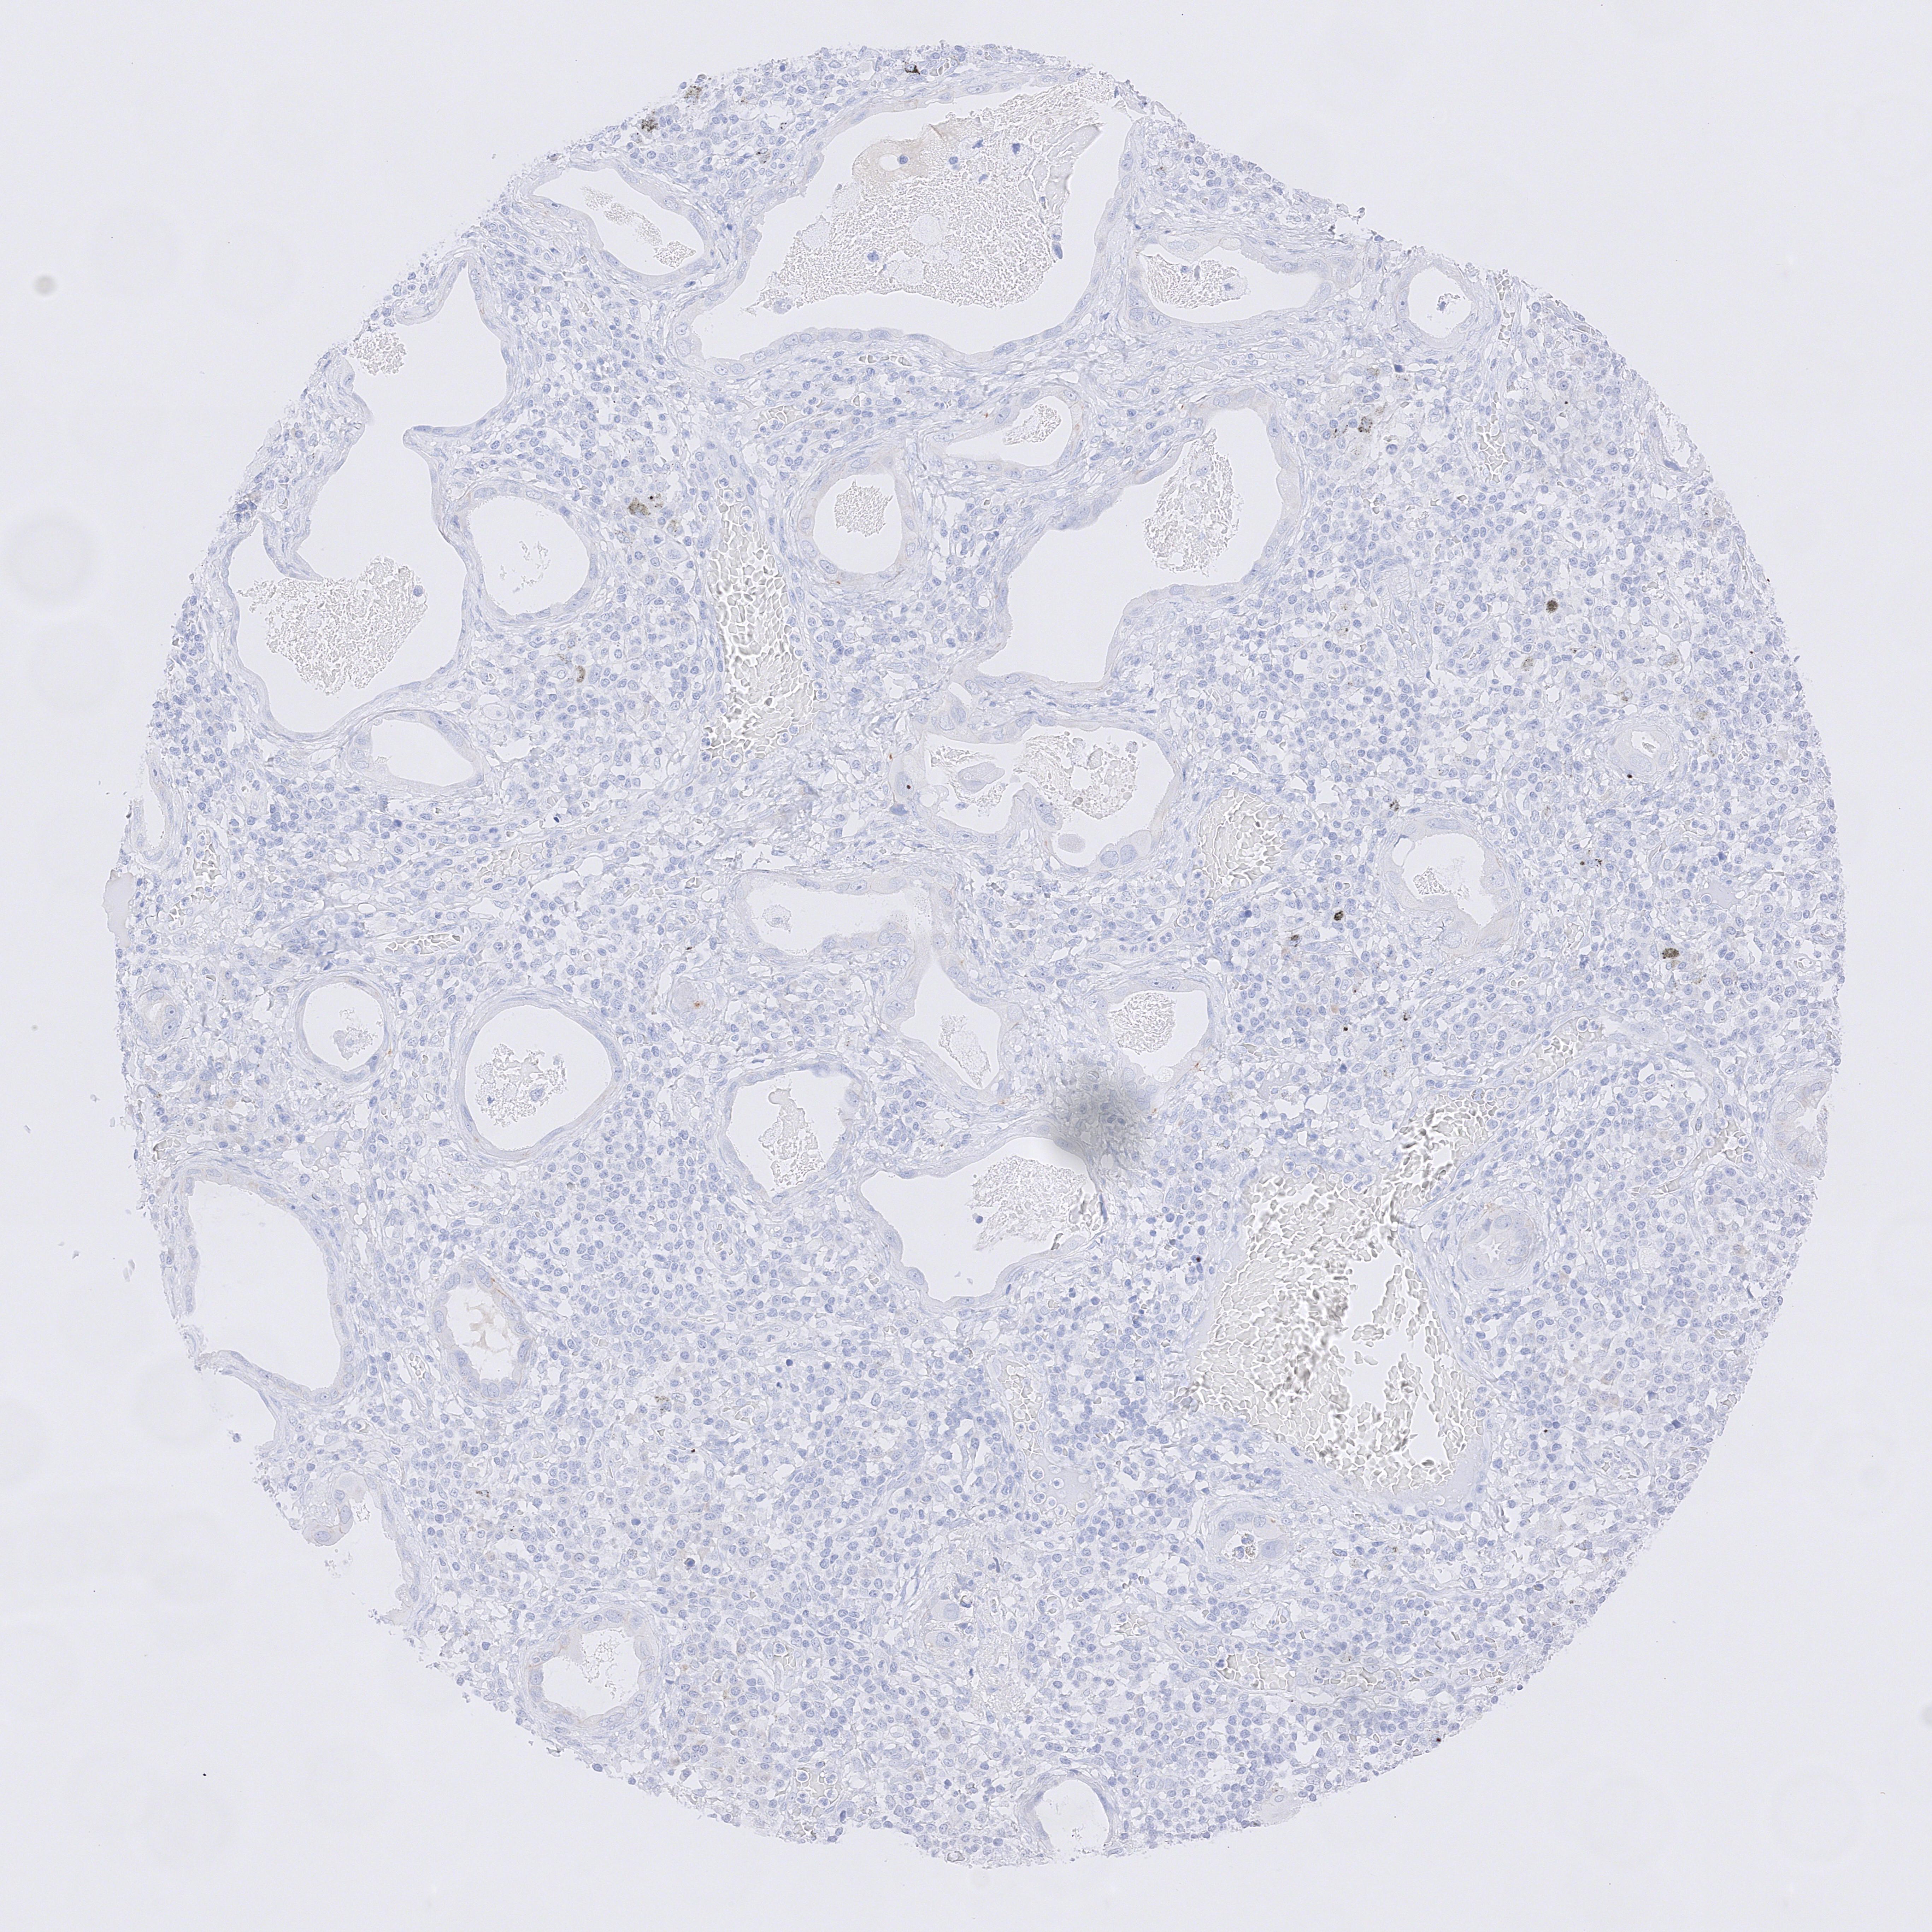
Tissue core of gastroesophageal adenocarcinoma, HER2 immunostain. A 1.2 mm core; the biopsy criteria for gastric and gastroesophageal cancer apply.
HER2 status: negative